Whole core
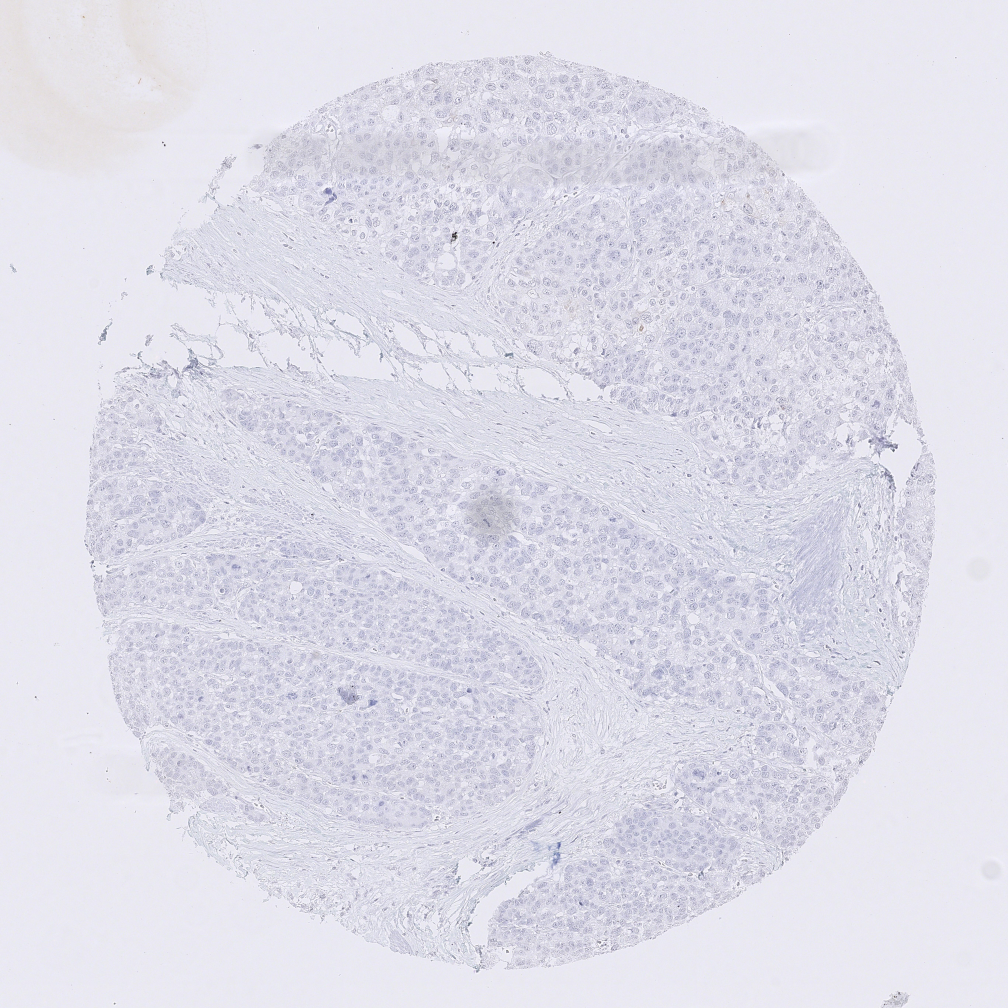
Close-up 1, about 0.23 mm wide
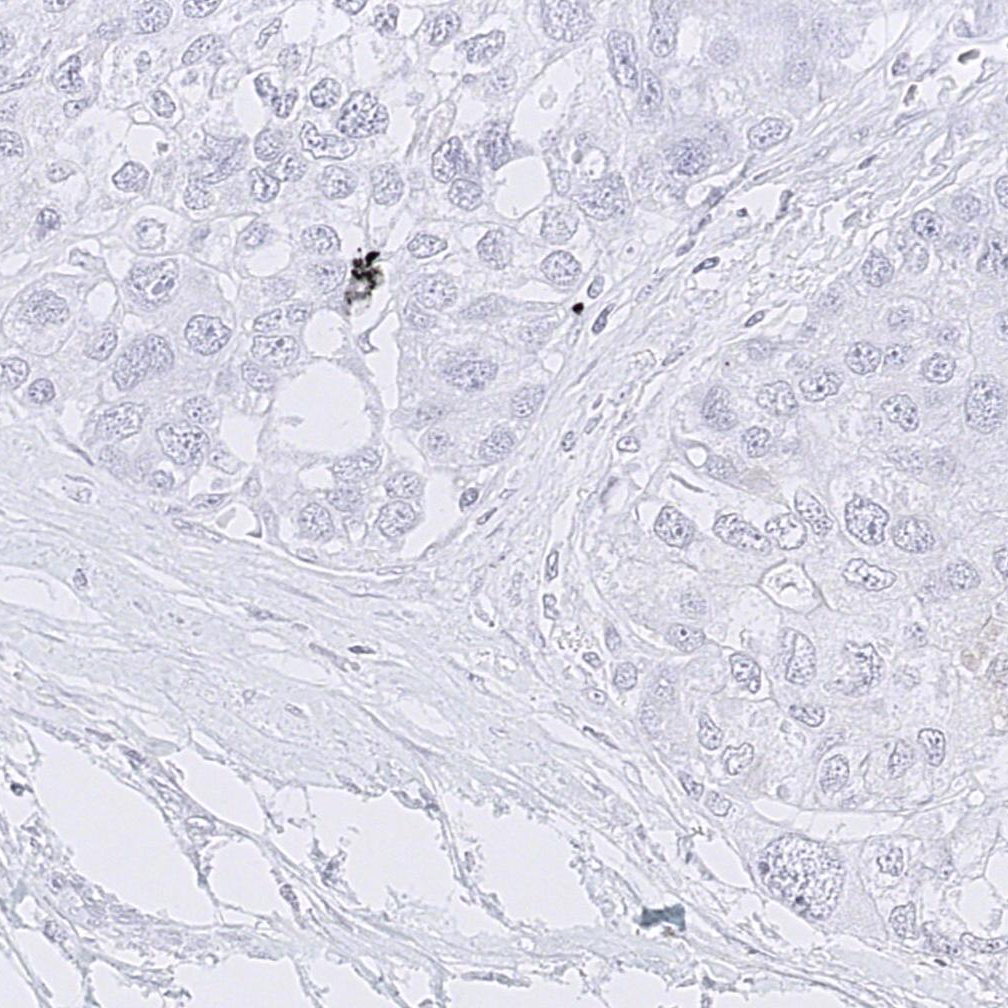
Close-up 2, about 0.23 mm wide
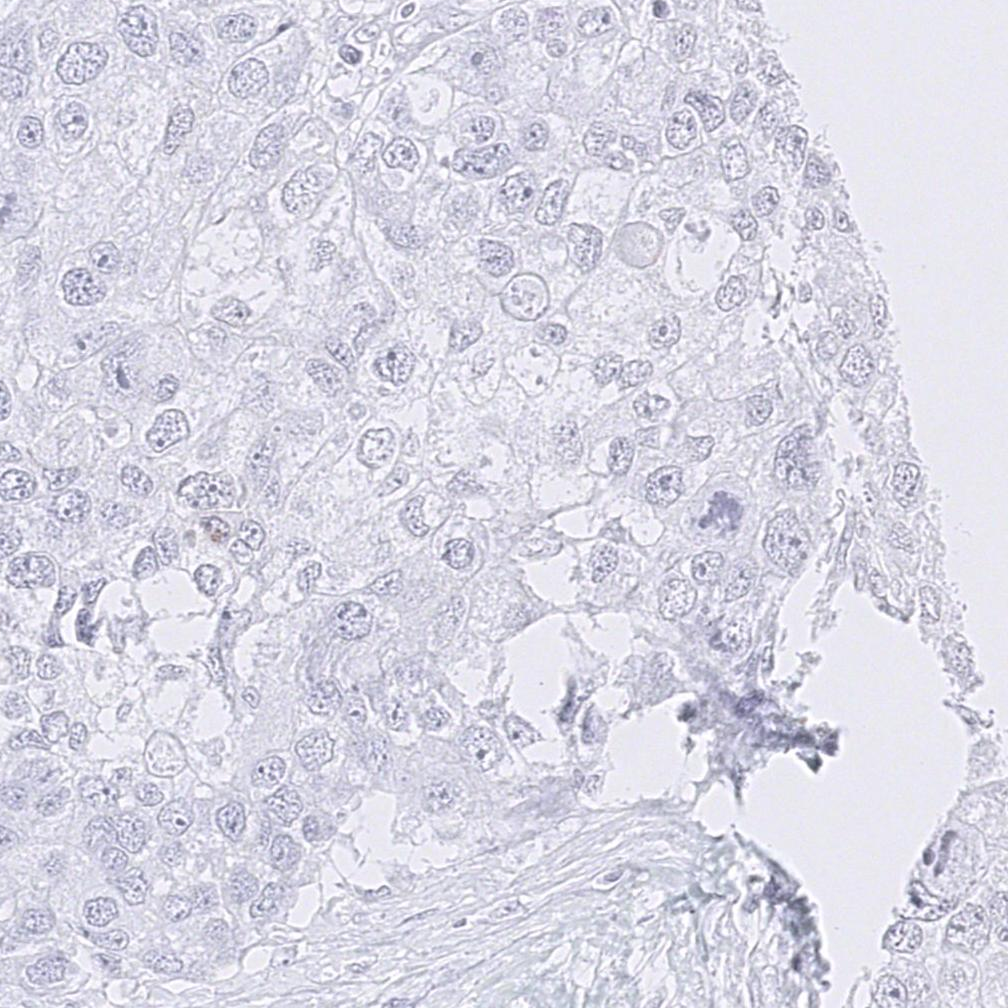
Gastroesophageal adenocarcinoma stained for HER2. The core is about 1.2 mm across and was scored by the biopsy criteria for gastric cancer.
IHC score: 0
Interpretation: negative